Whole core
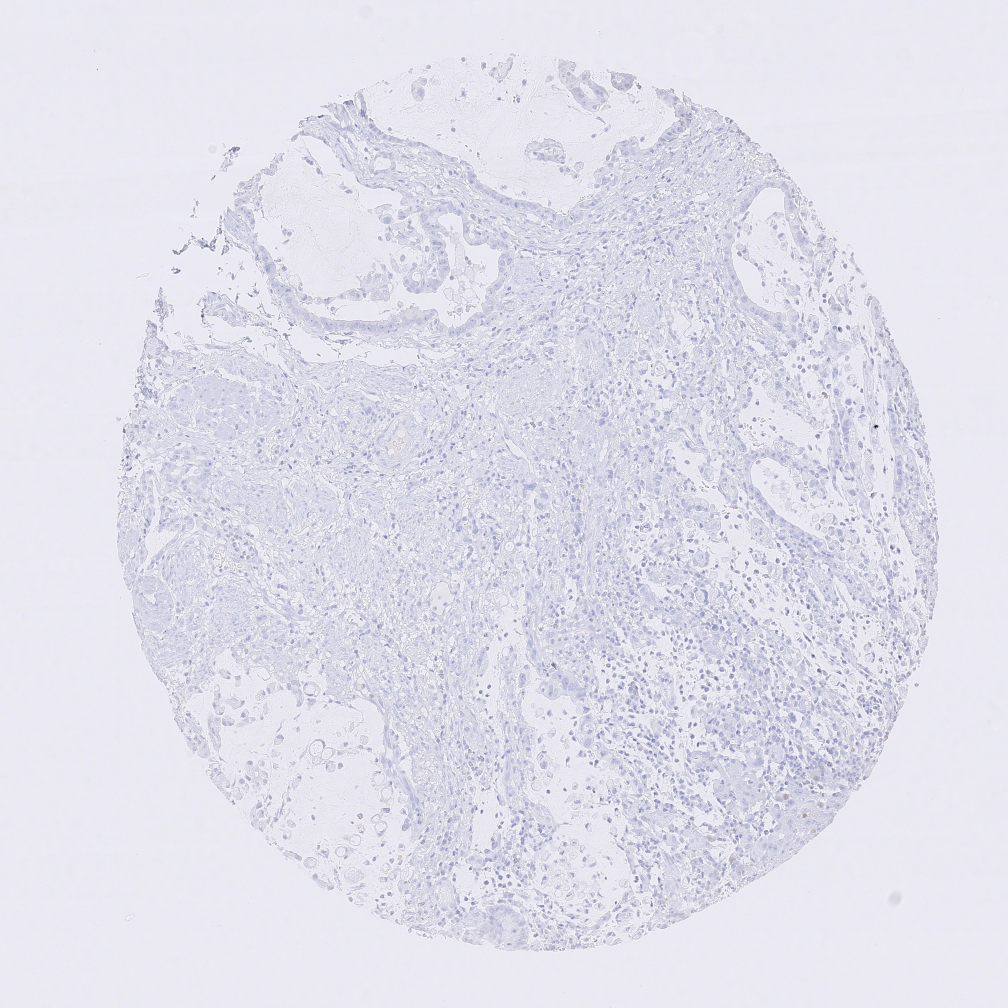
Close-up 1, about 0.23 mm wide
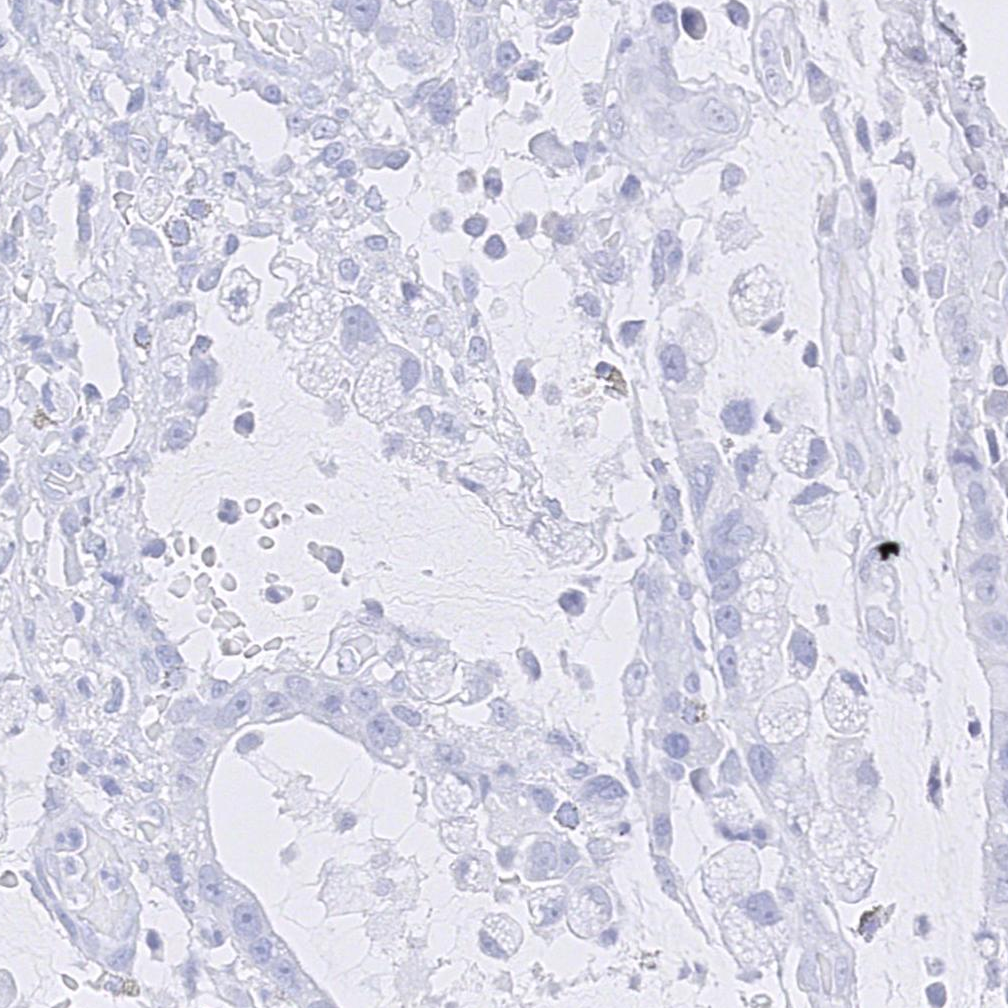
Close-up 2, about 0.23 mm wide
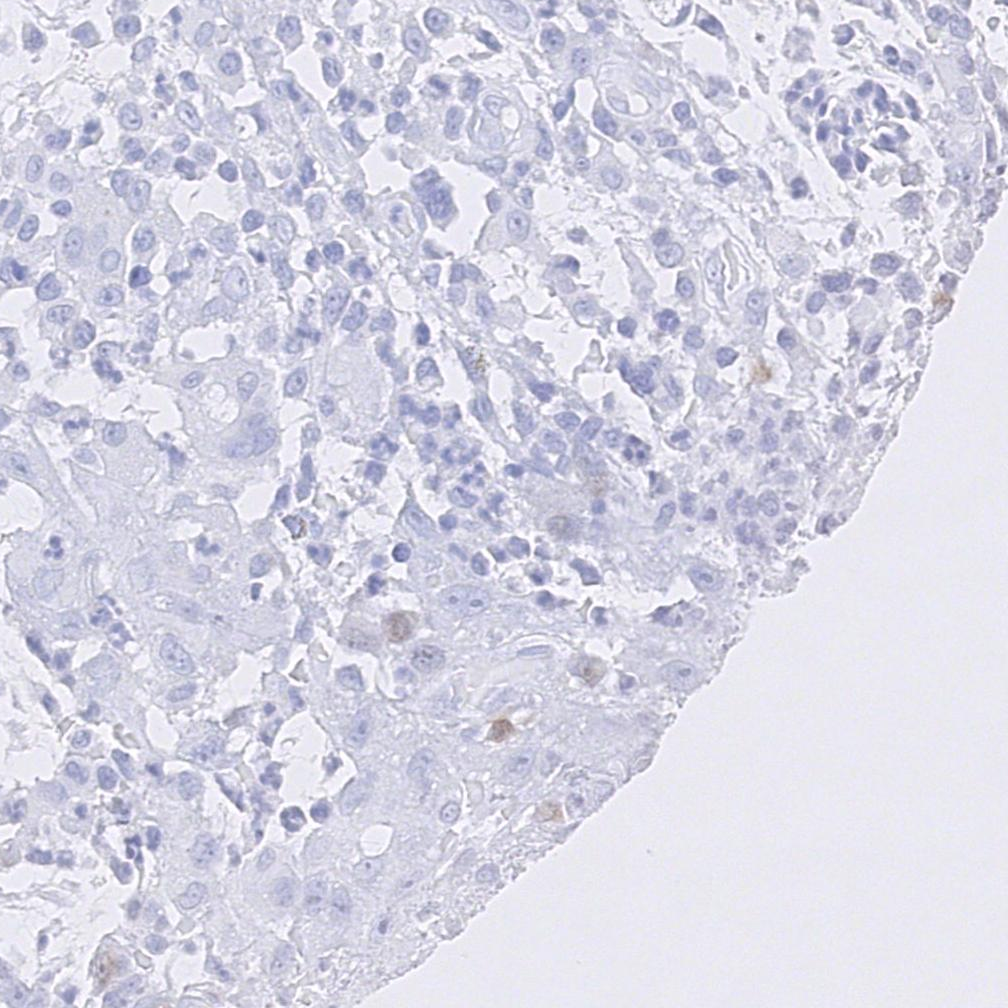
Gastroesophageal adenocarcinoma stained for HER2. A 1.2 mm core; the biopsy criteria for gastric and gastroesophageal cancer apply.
IHC score: 0
Interpretation: negative